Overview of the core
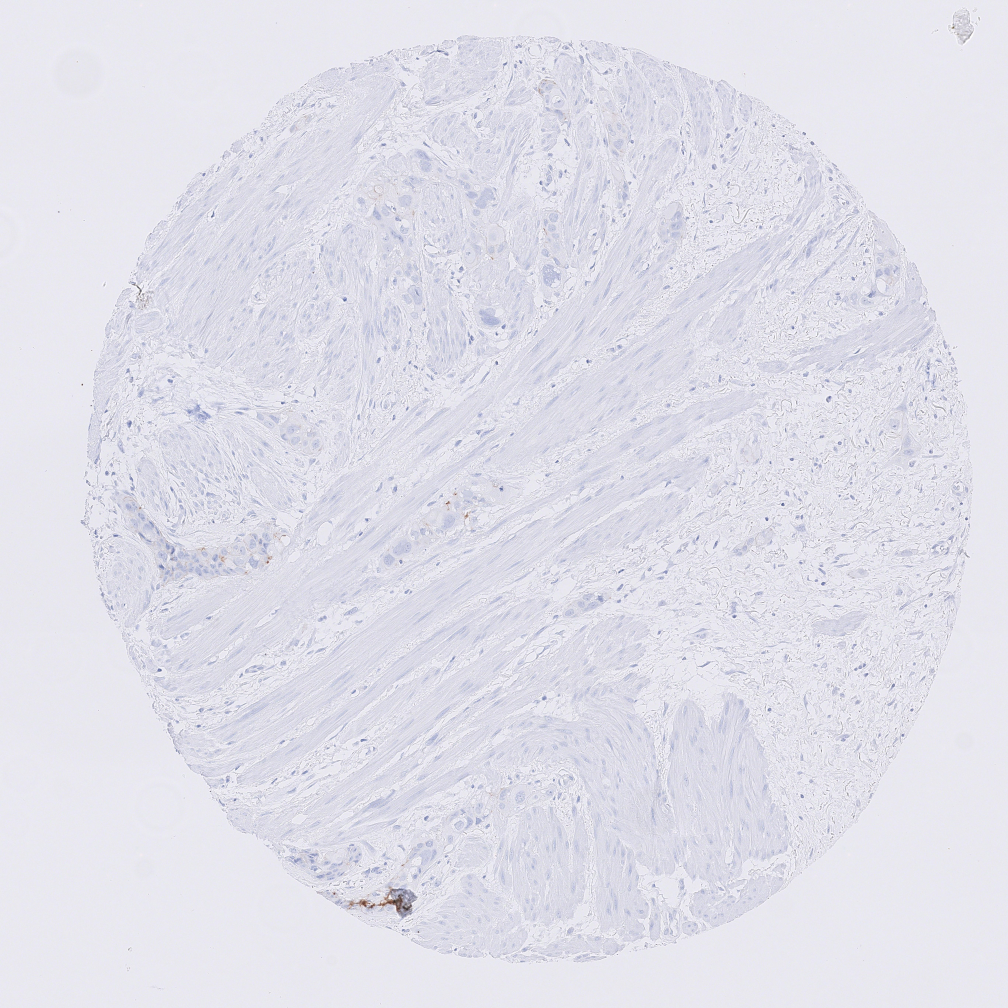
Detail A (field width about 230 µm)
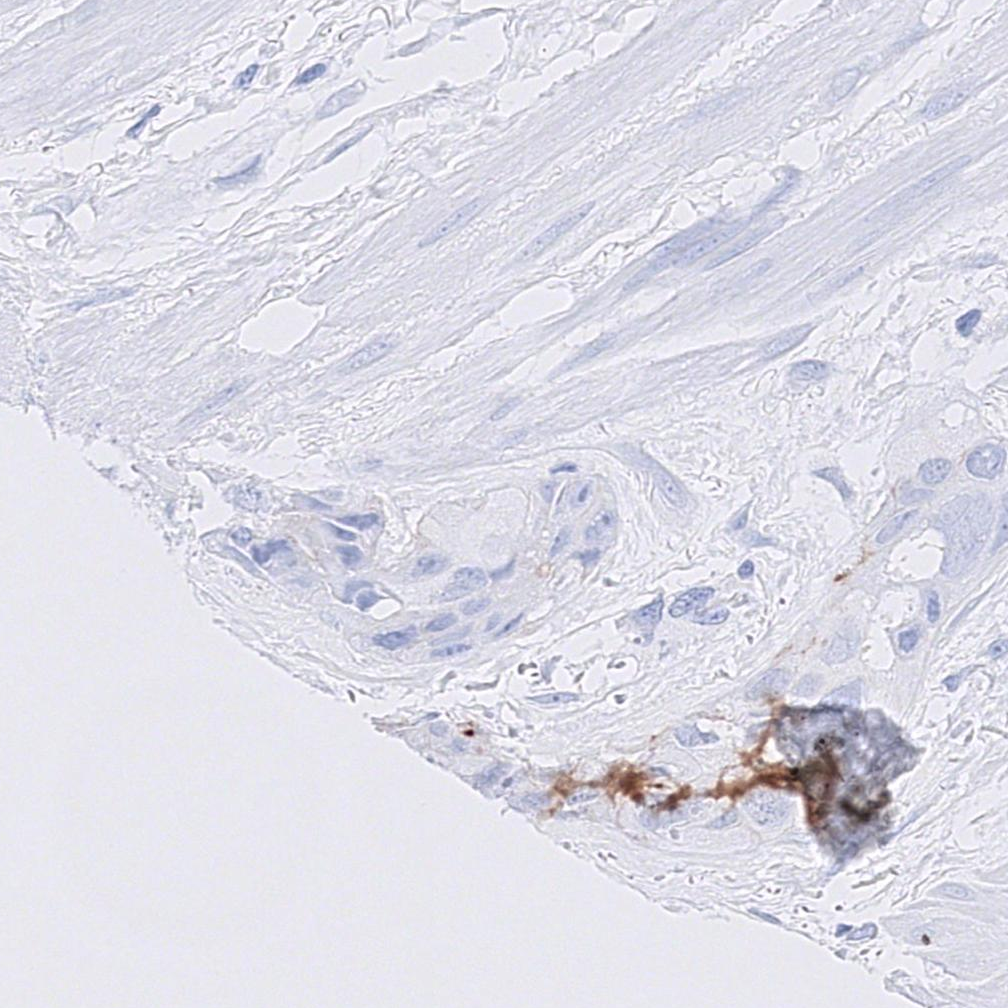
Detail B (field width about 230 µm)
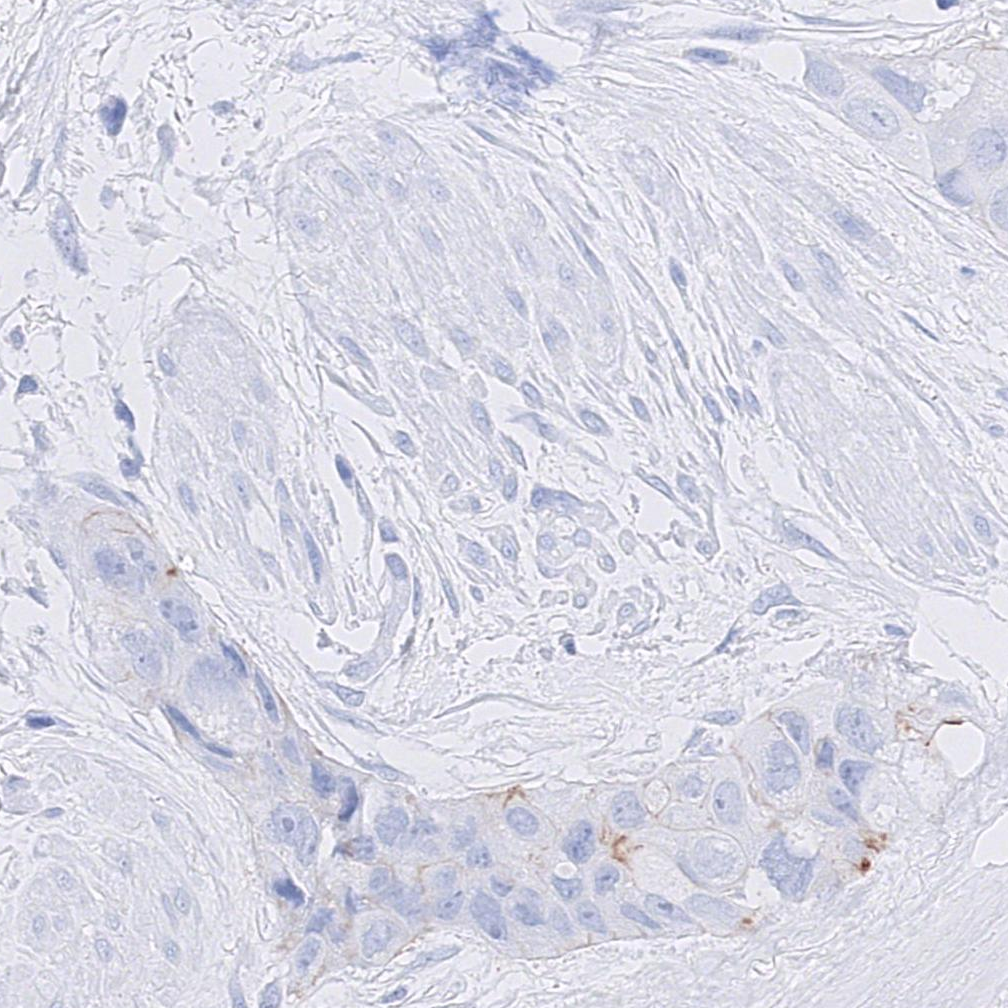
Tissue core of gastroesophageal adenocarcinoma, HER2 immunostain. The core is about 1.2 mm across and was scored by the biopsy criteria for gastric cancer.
HER2 score: 0
Interpretation: negative